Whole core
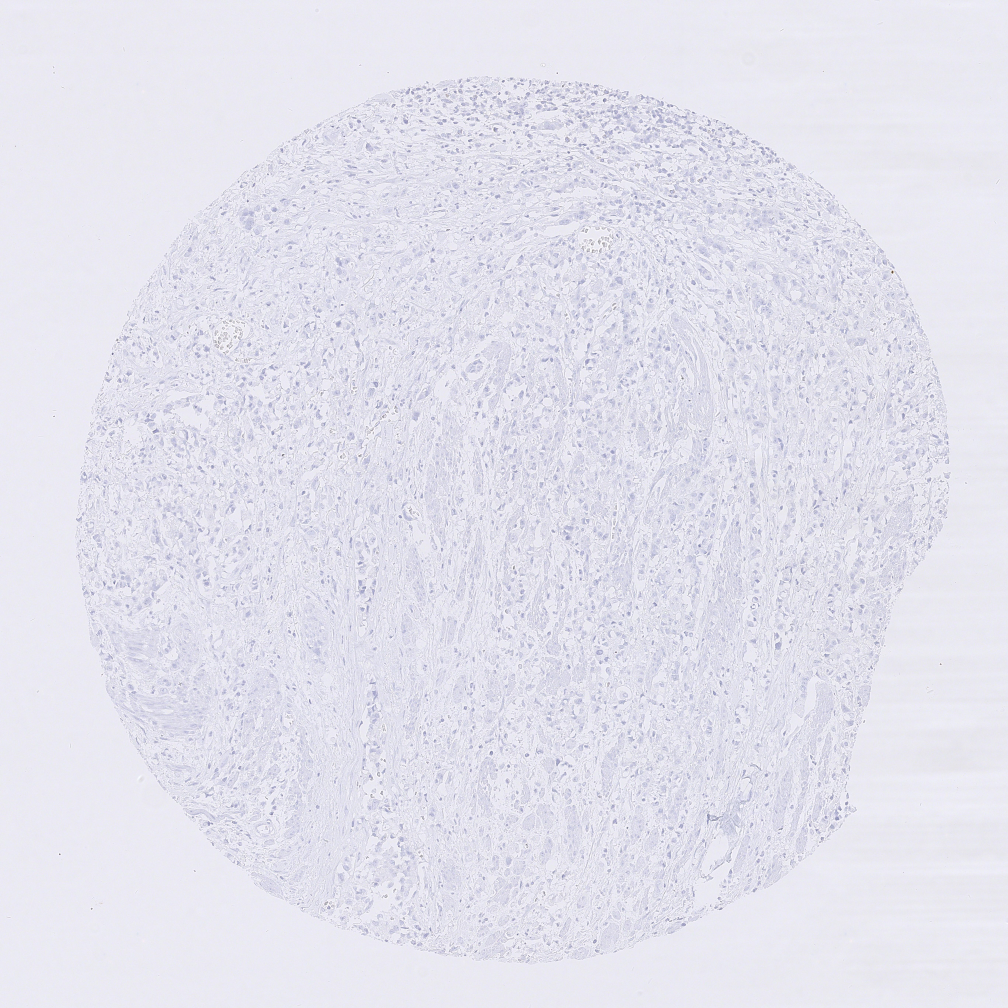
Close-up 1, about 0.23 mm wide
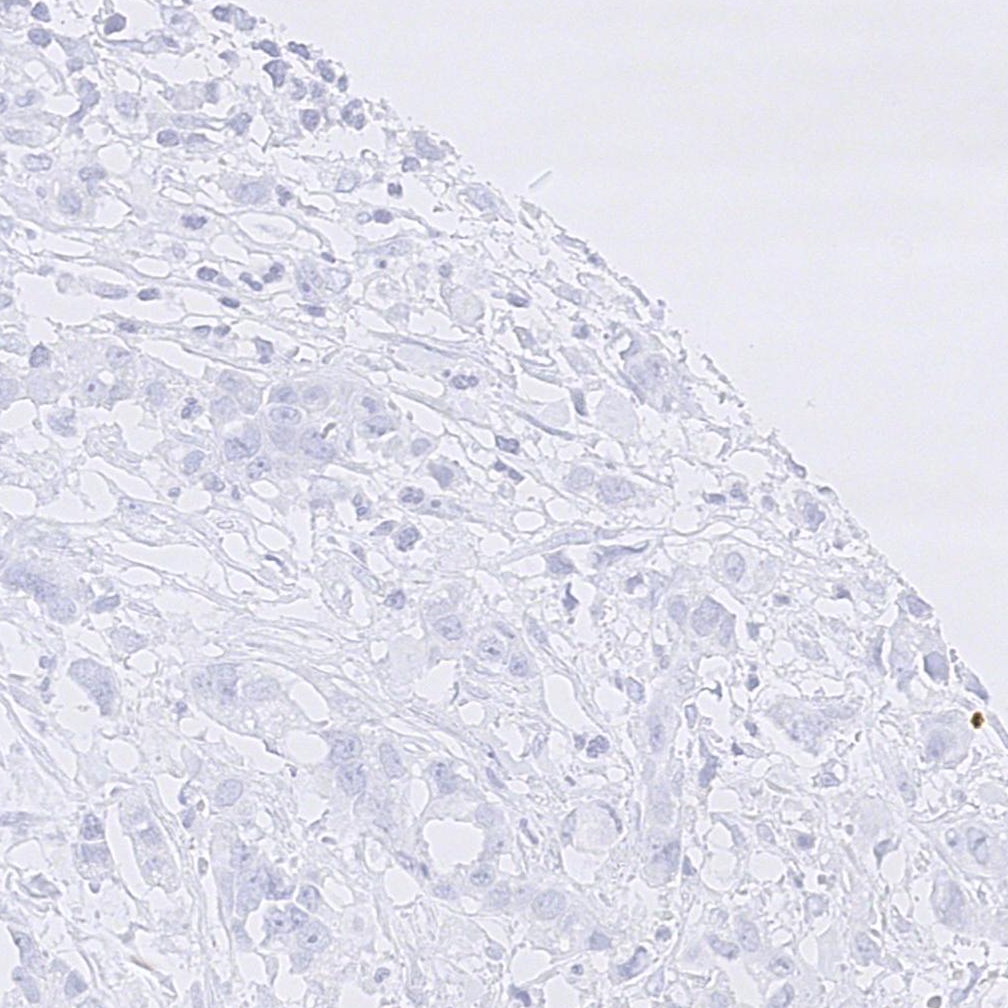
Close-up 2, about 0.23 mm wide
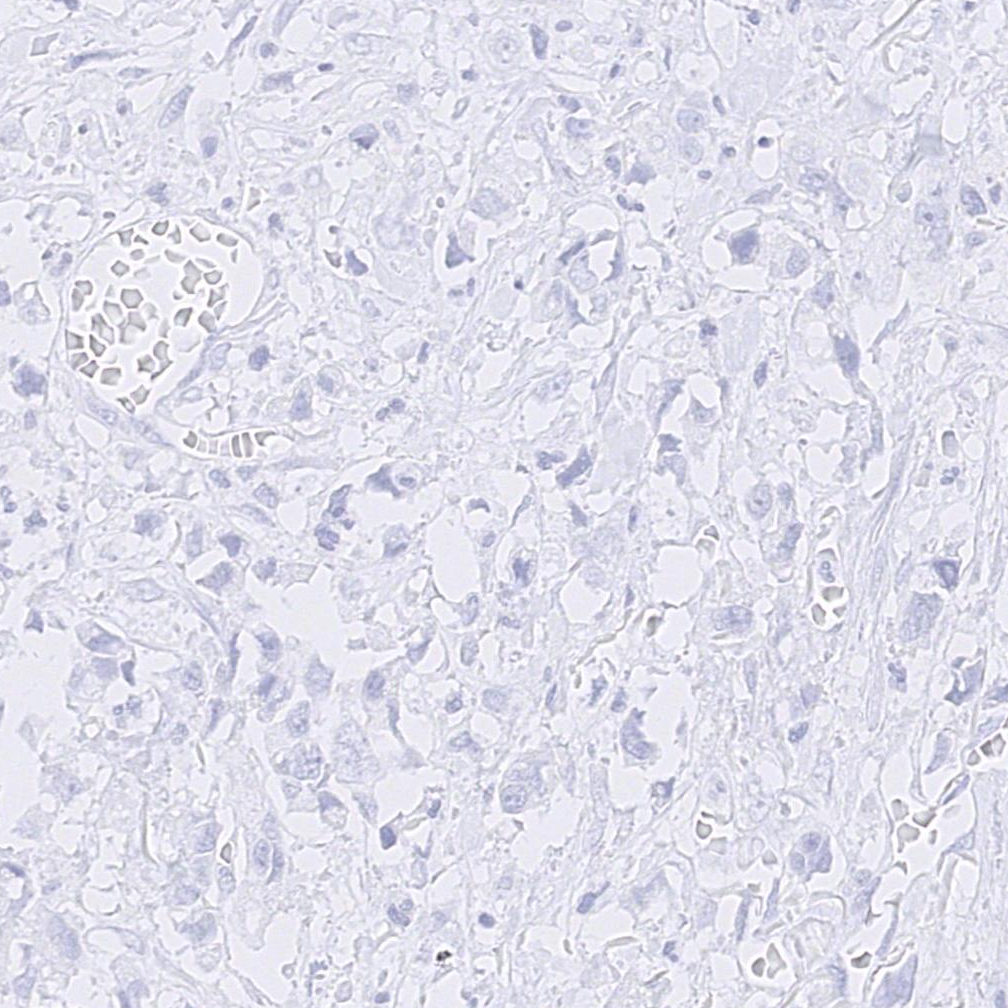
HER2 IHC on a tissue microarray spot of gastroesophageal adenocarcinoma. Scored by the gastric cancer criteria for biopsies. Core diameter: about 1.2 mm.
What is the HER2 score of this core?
IHC score 0, defined as no membrane staining, or staining in fewer than 5 tumor cells. The result is negative.